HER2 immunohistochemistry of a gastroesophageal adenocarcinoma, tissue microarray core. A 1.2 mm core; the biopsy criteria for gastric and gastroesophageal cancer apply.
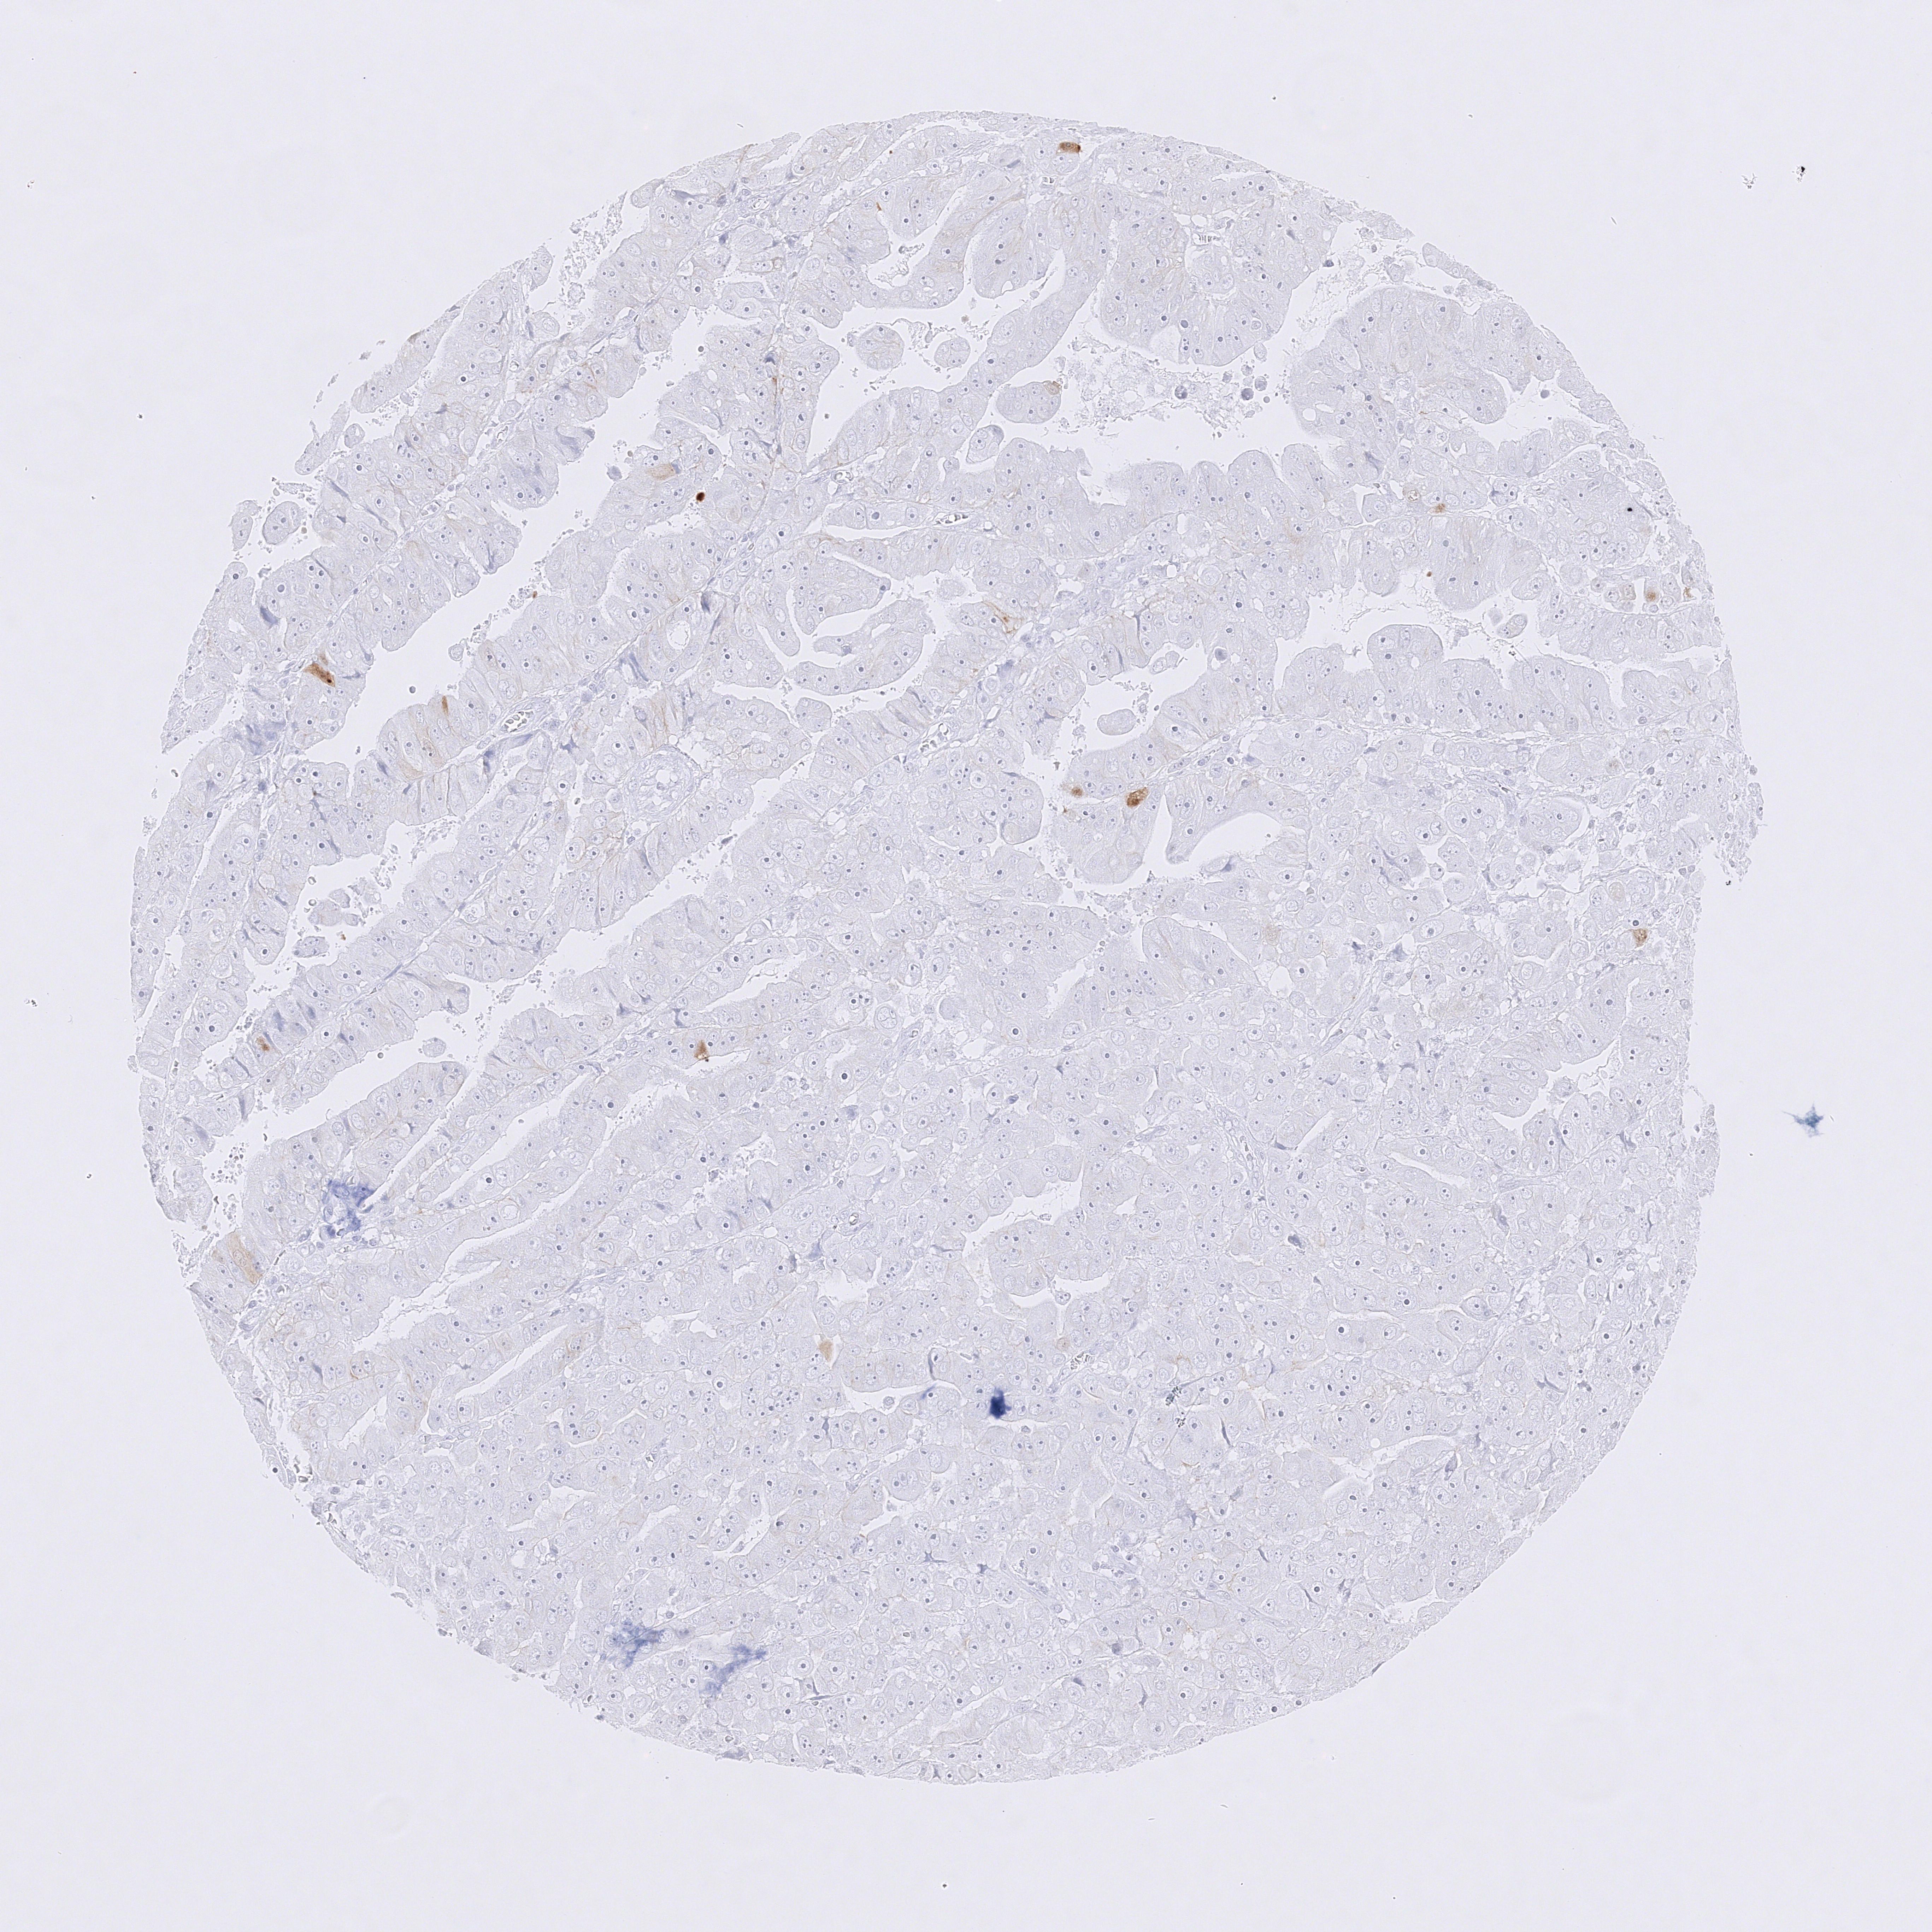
HER2 score 0, defined as no group of 5 or more tumor cells with membrane staining. The result is negative.